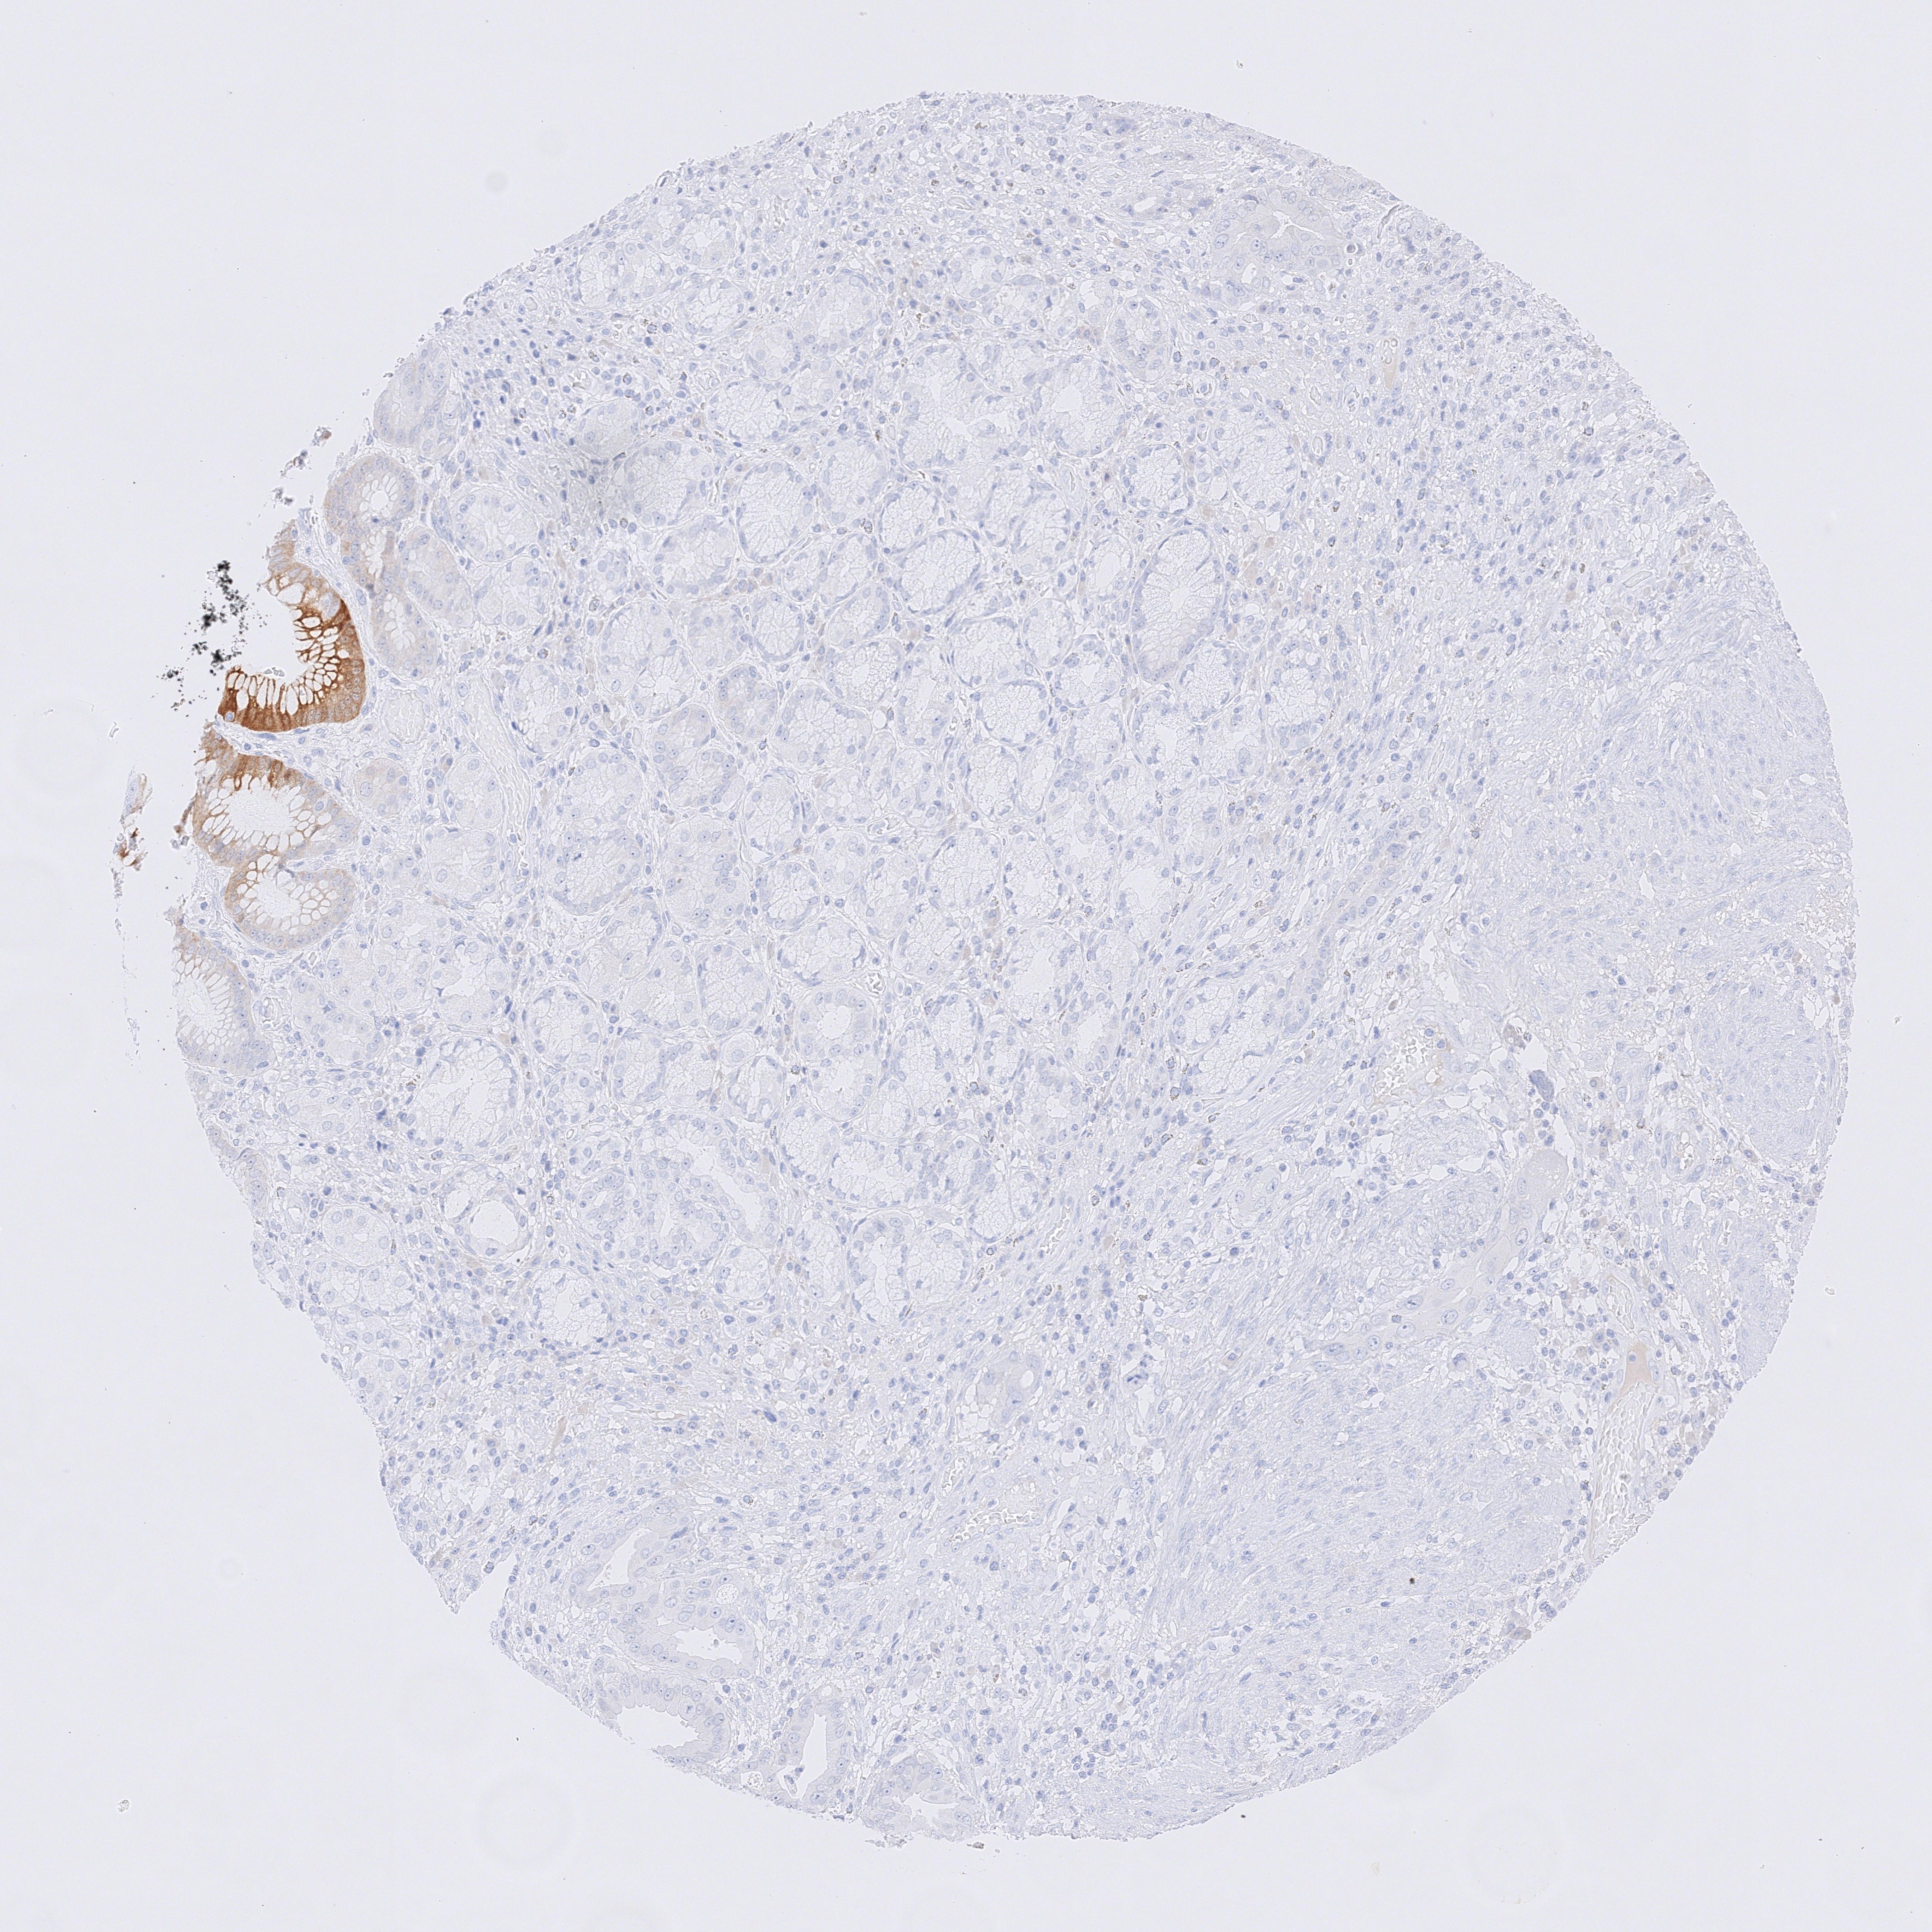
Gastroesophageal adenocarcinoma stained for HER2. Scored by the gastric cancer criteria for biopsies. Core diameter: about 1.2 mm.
{"her2_status": "negative"}